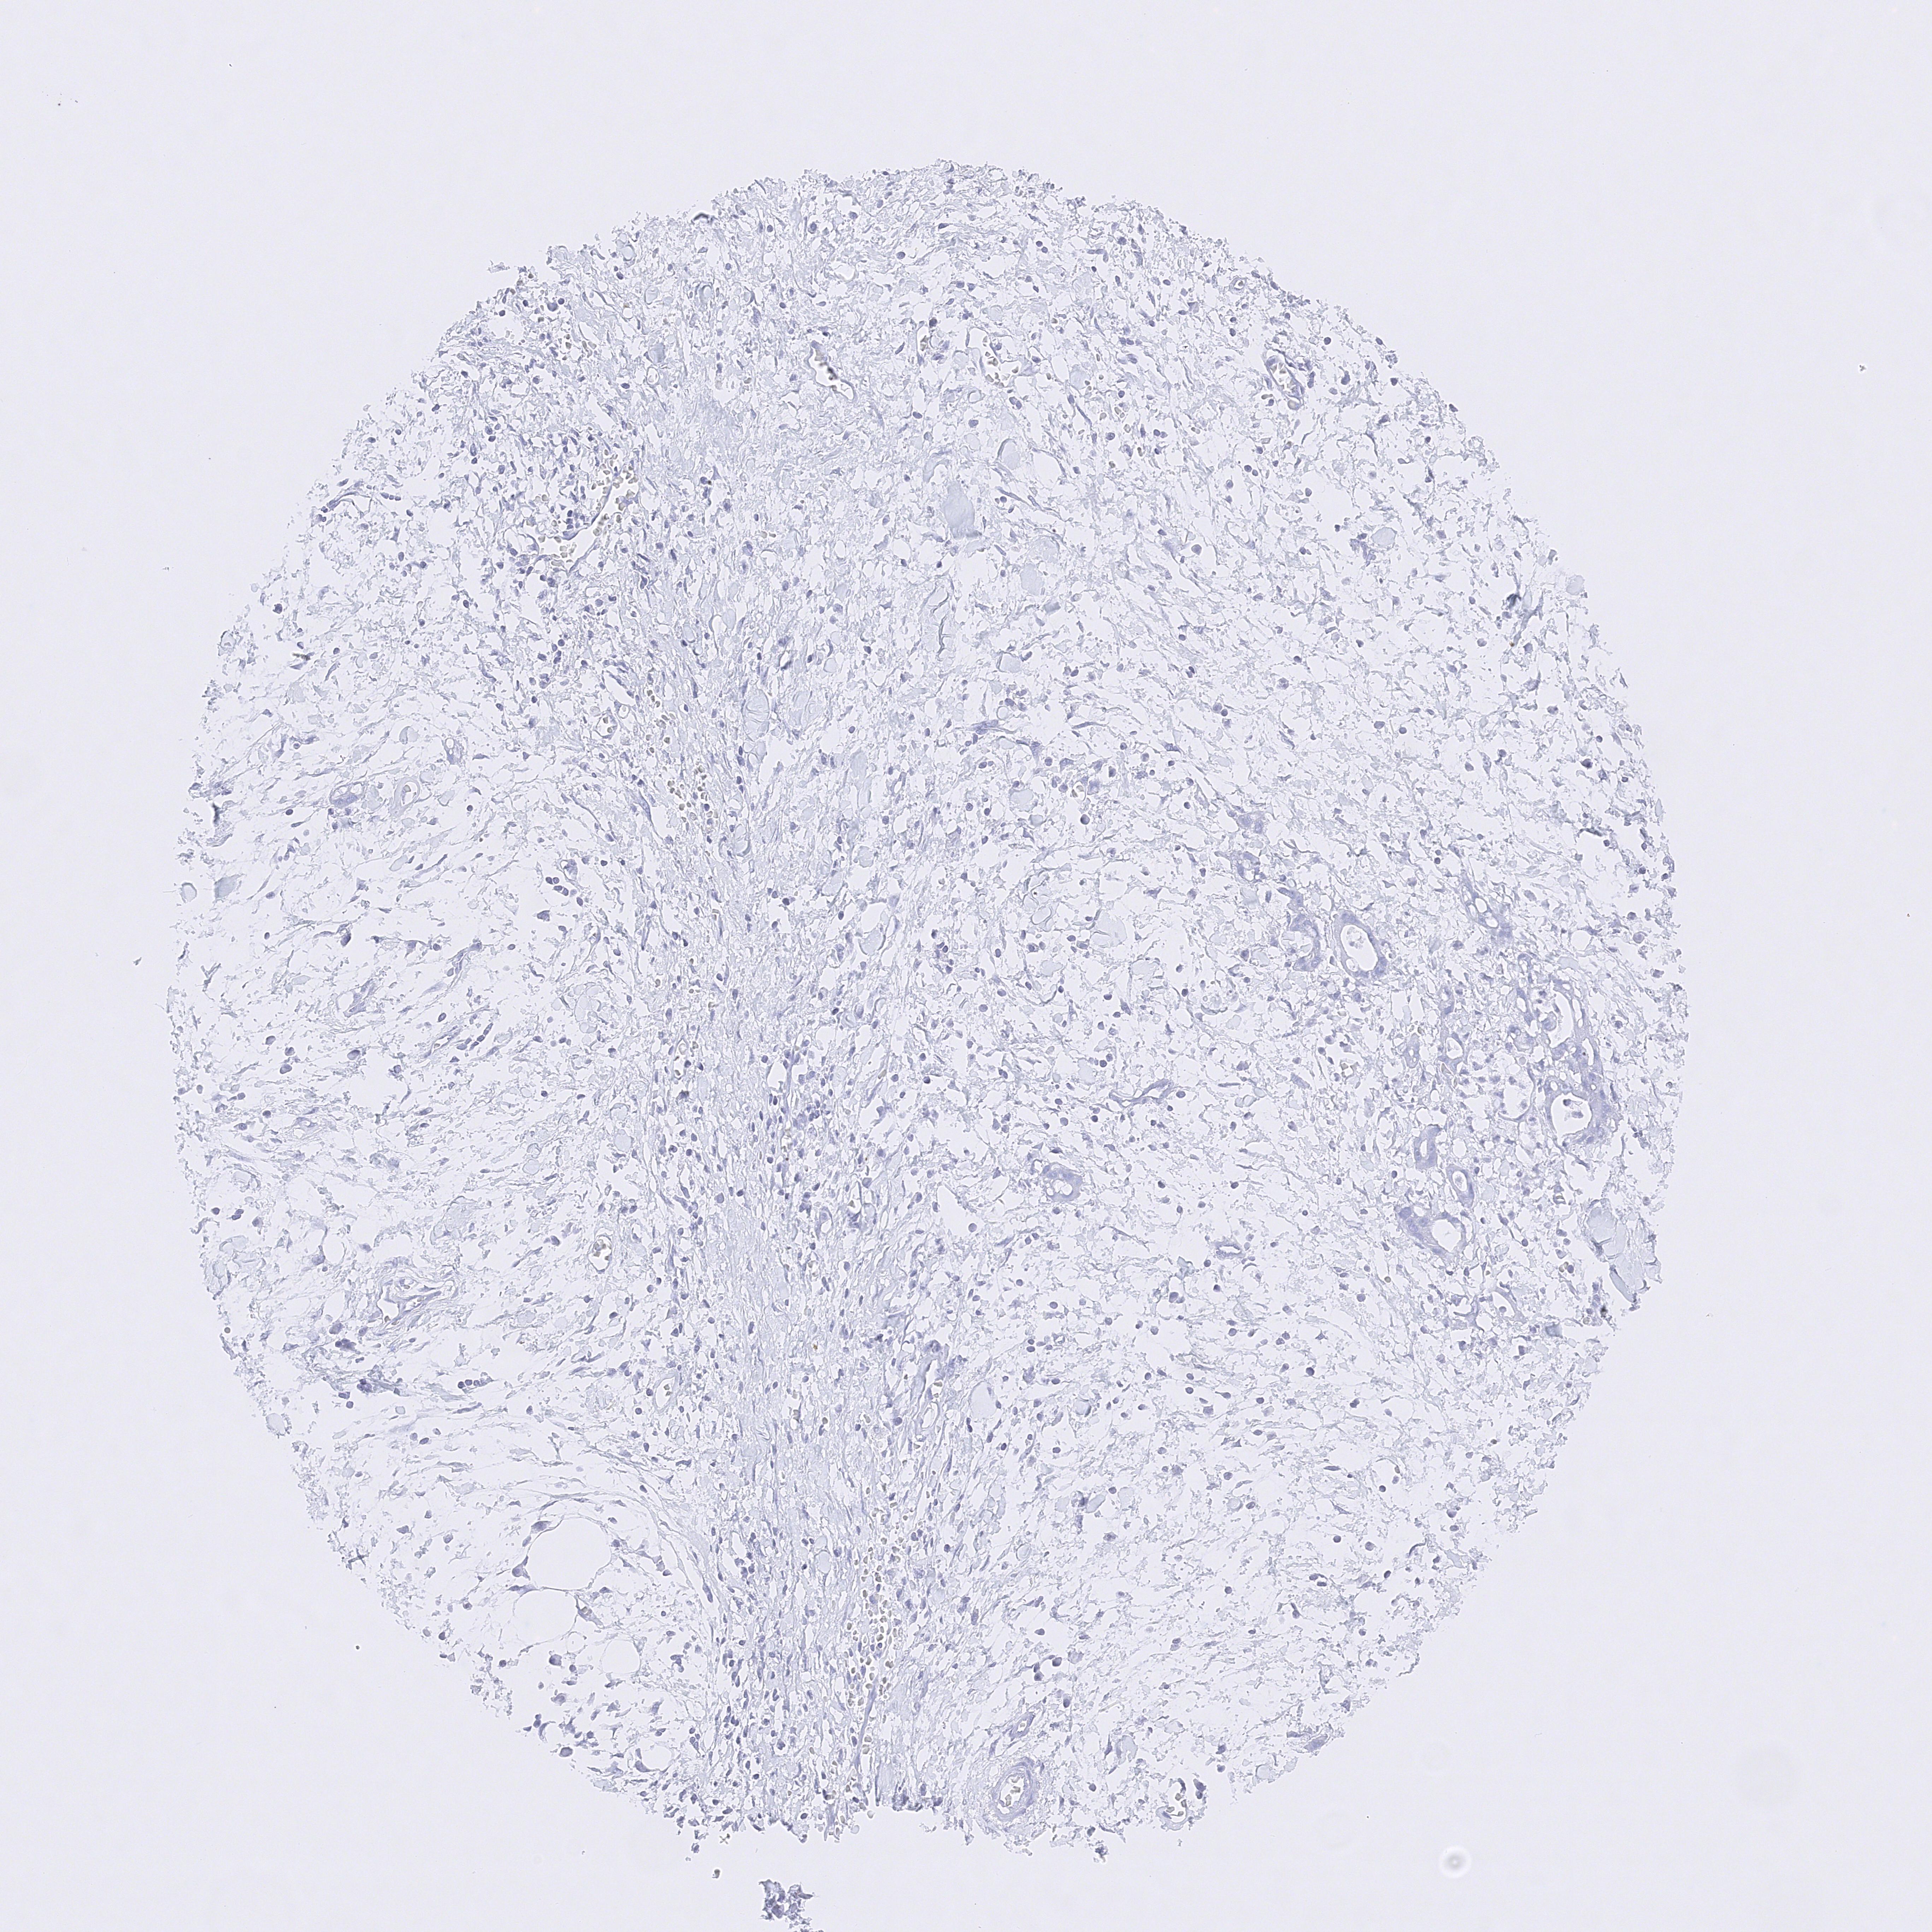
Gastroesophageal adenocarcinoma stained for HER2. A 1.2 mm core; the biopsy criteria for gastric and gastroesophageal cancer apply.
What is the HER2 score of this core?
IHC score: 0 (negative).